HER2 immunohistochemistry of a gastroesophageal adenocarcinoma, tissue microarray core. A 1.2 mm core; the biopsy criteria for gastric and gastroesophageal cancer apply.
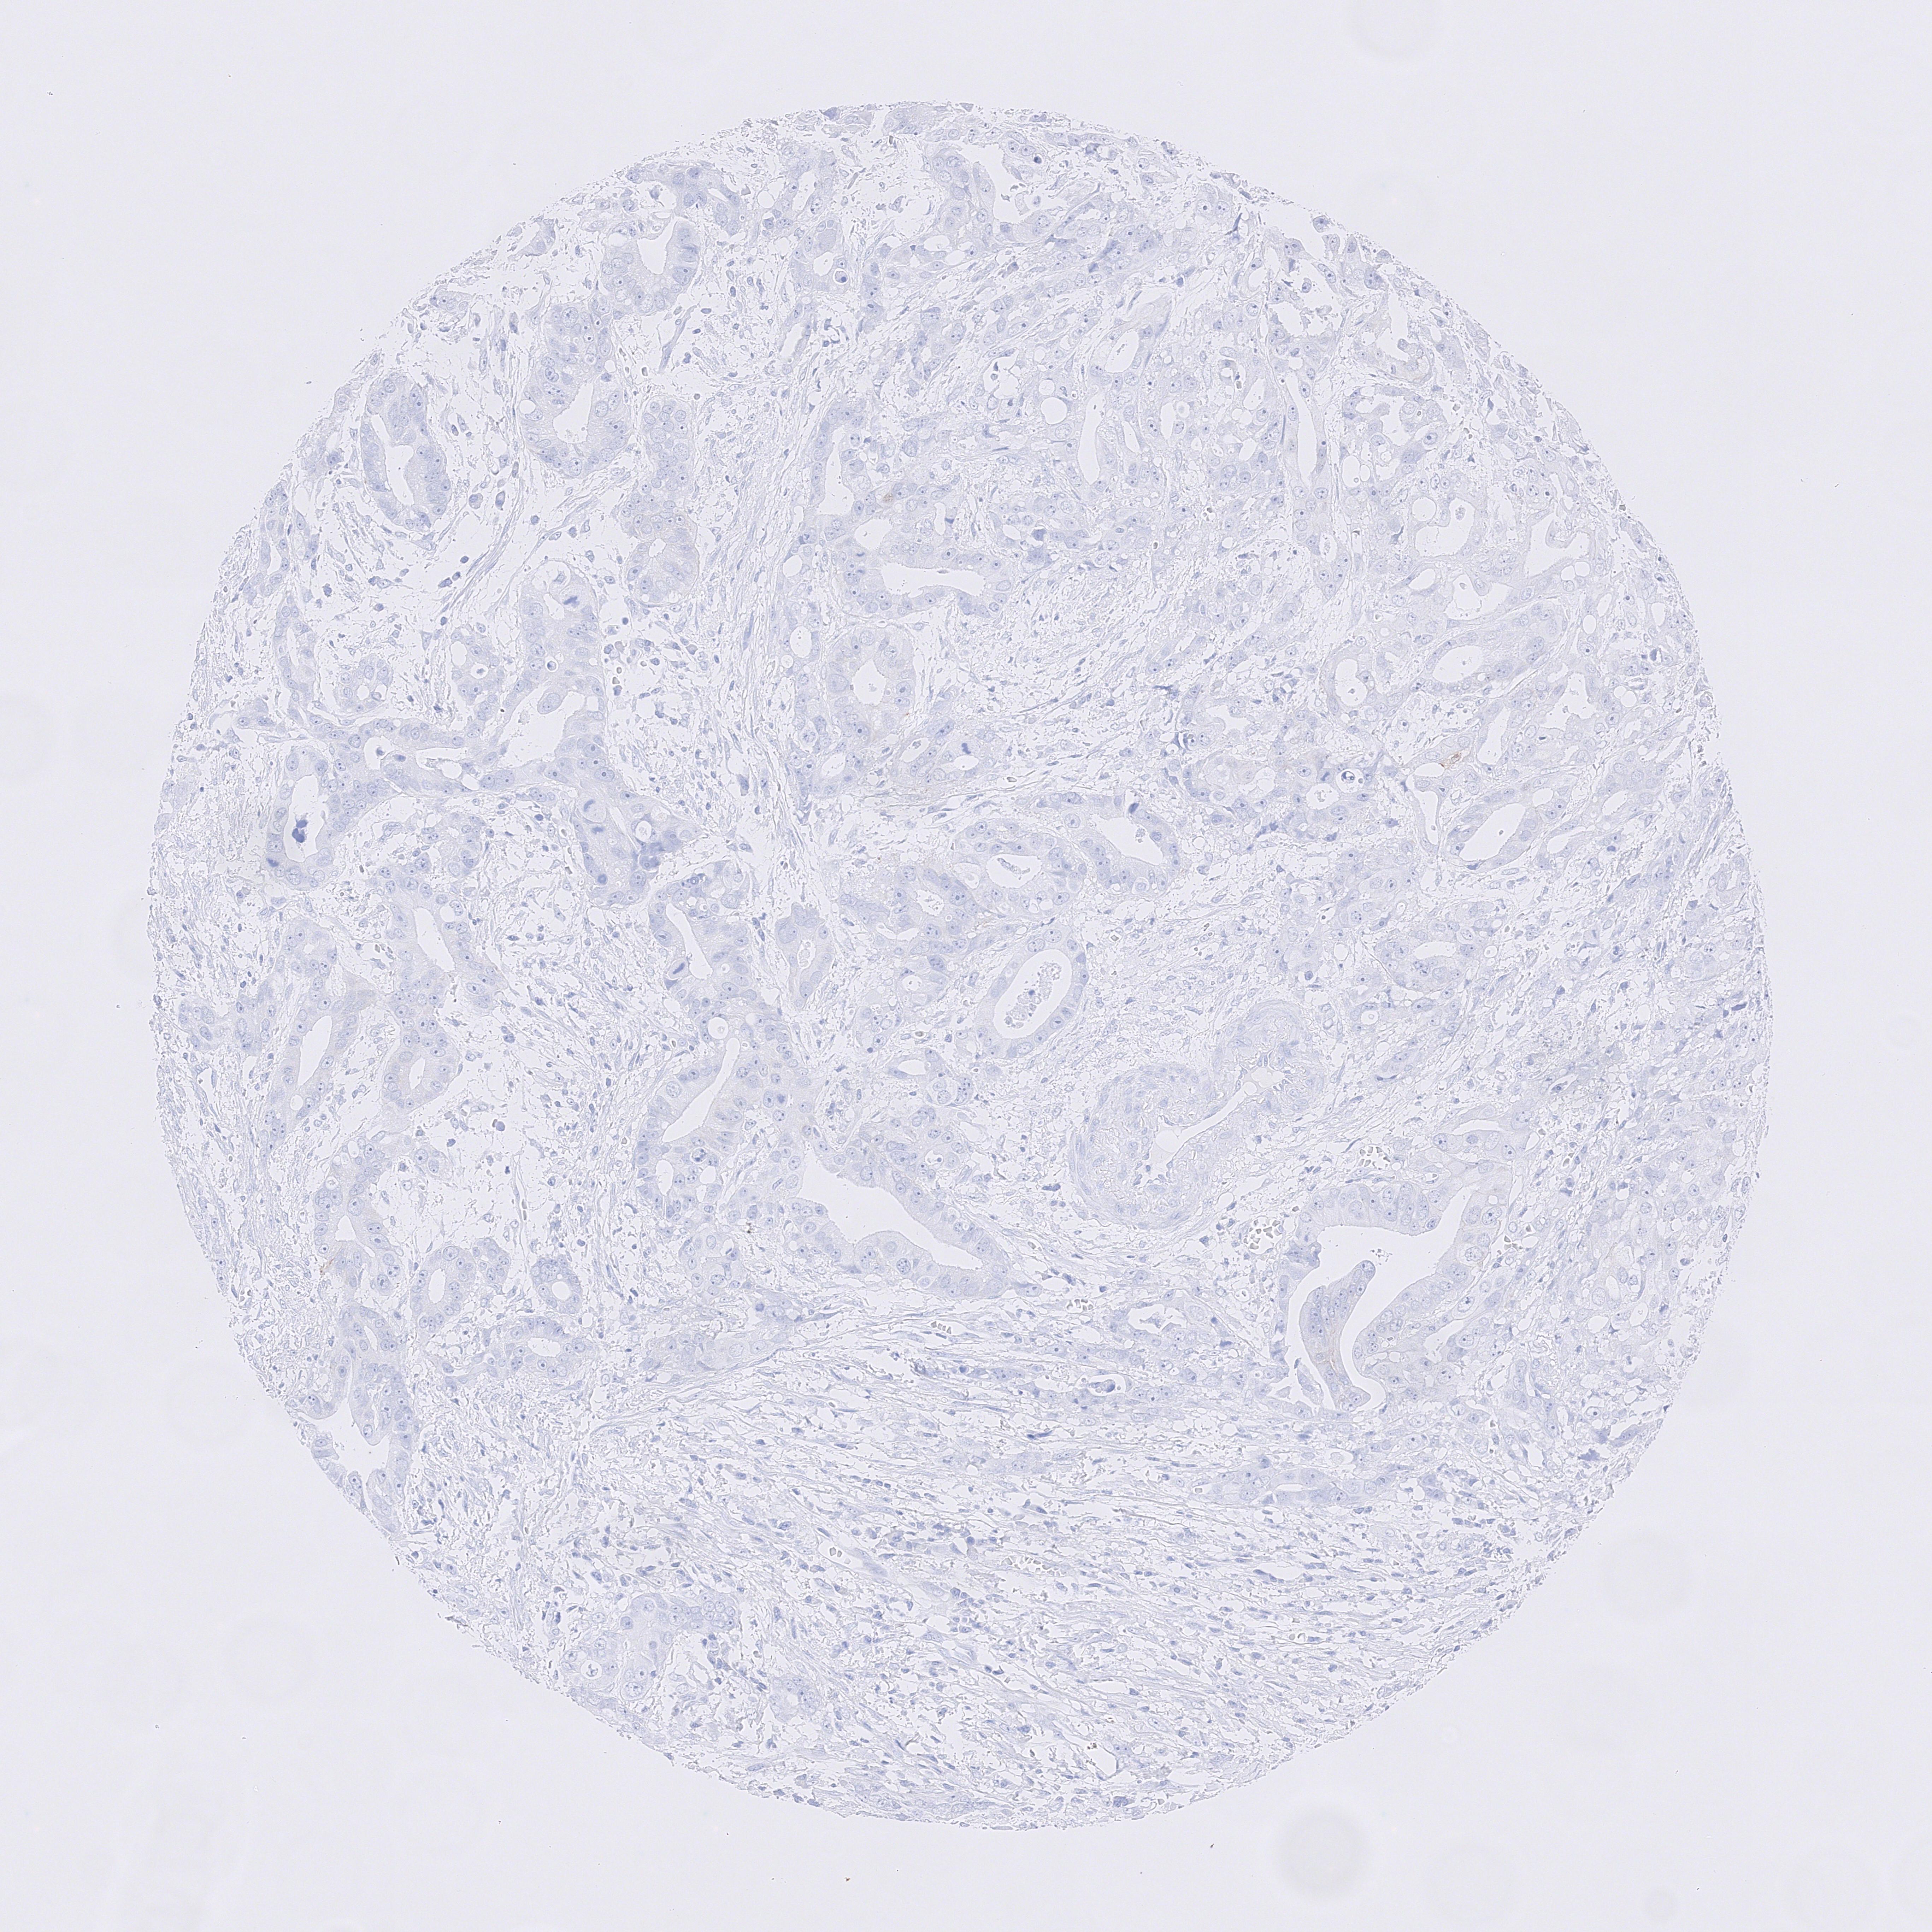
IHC score: 0
Interpretation: negative